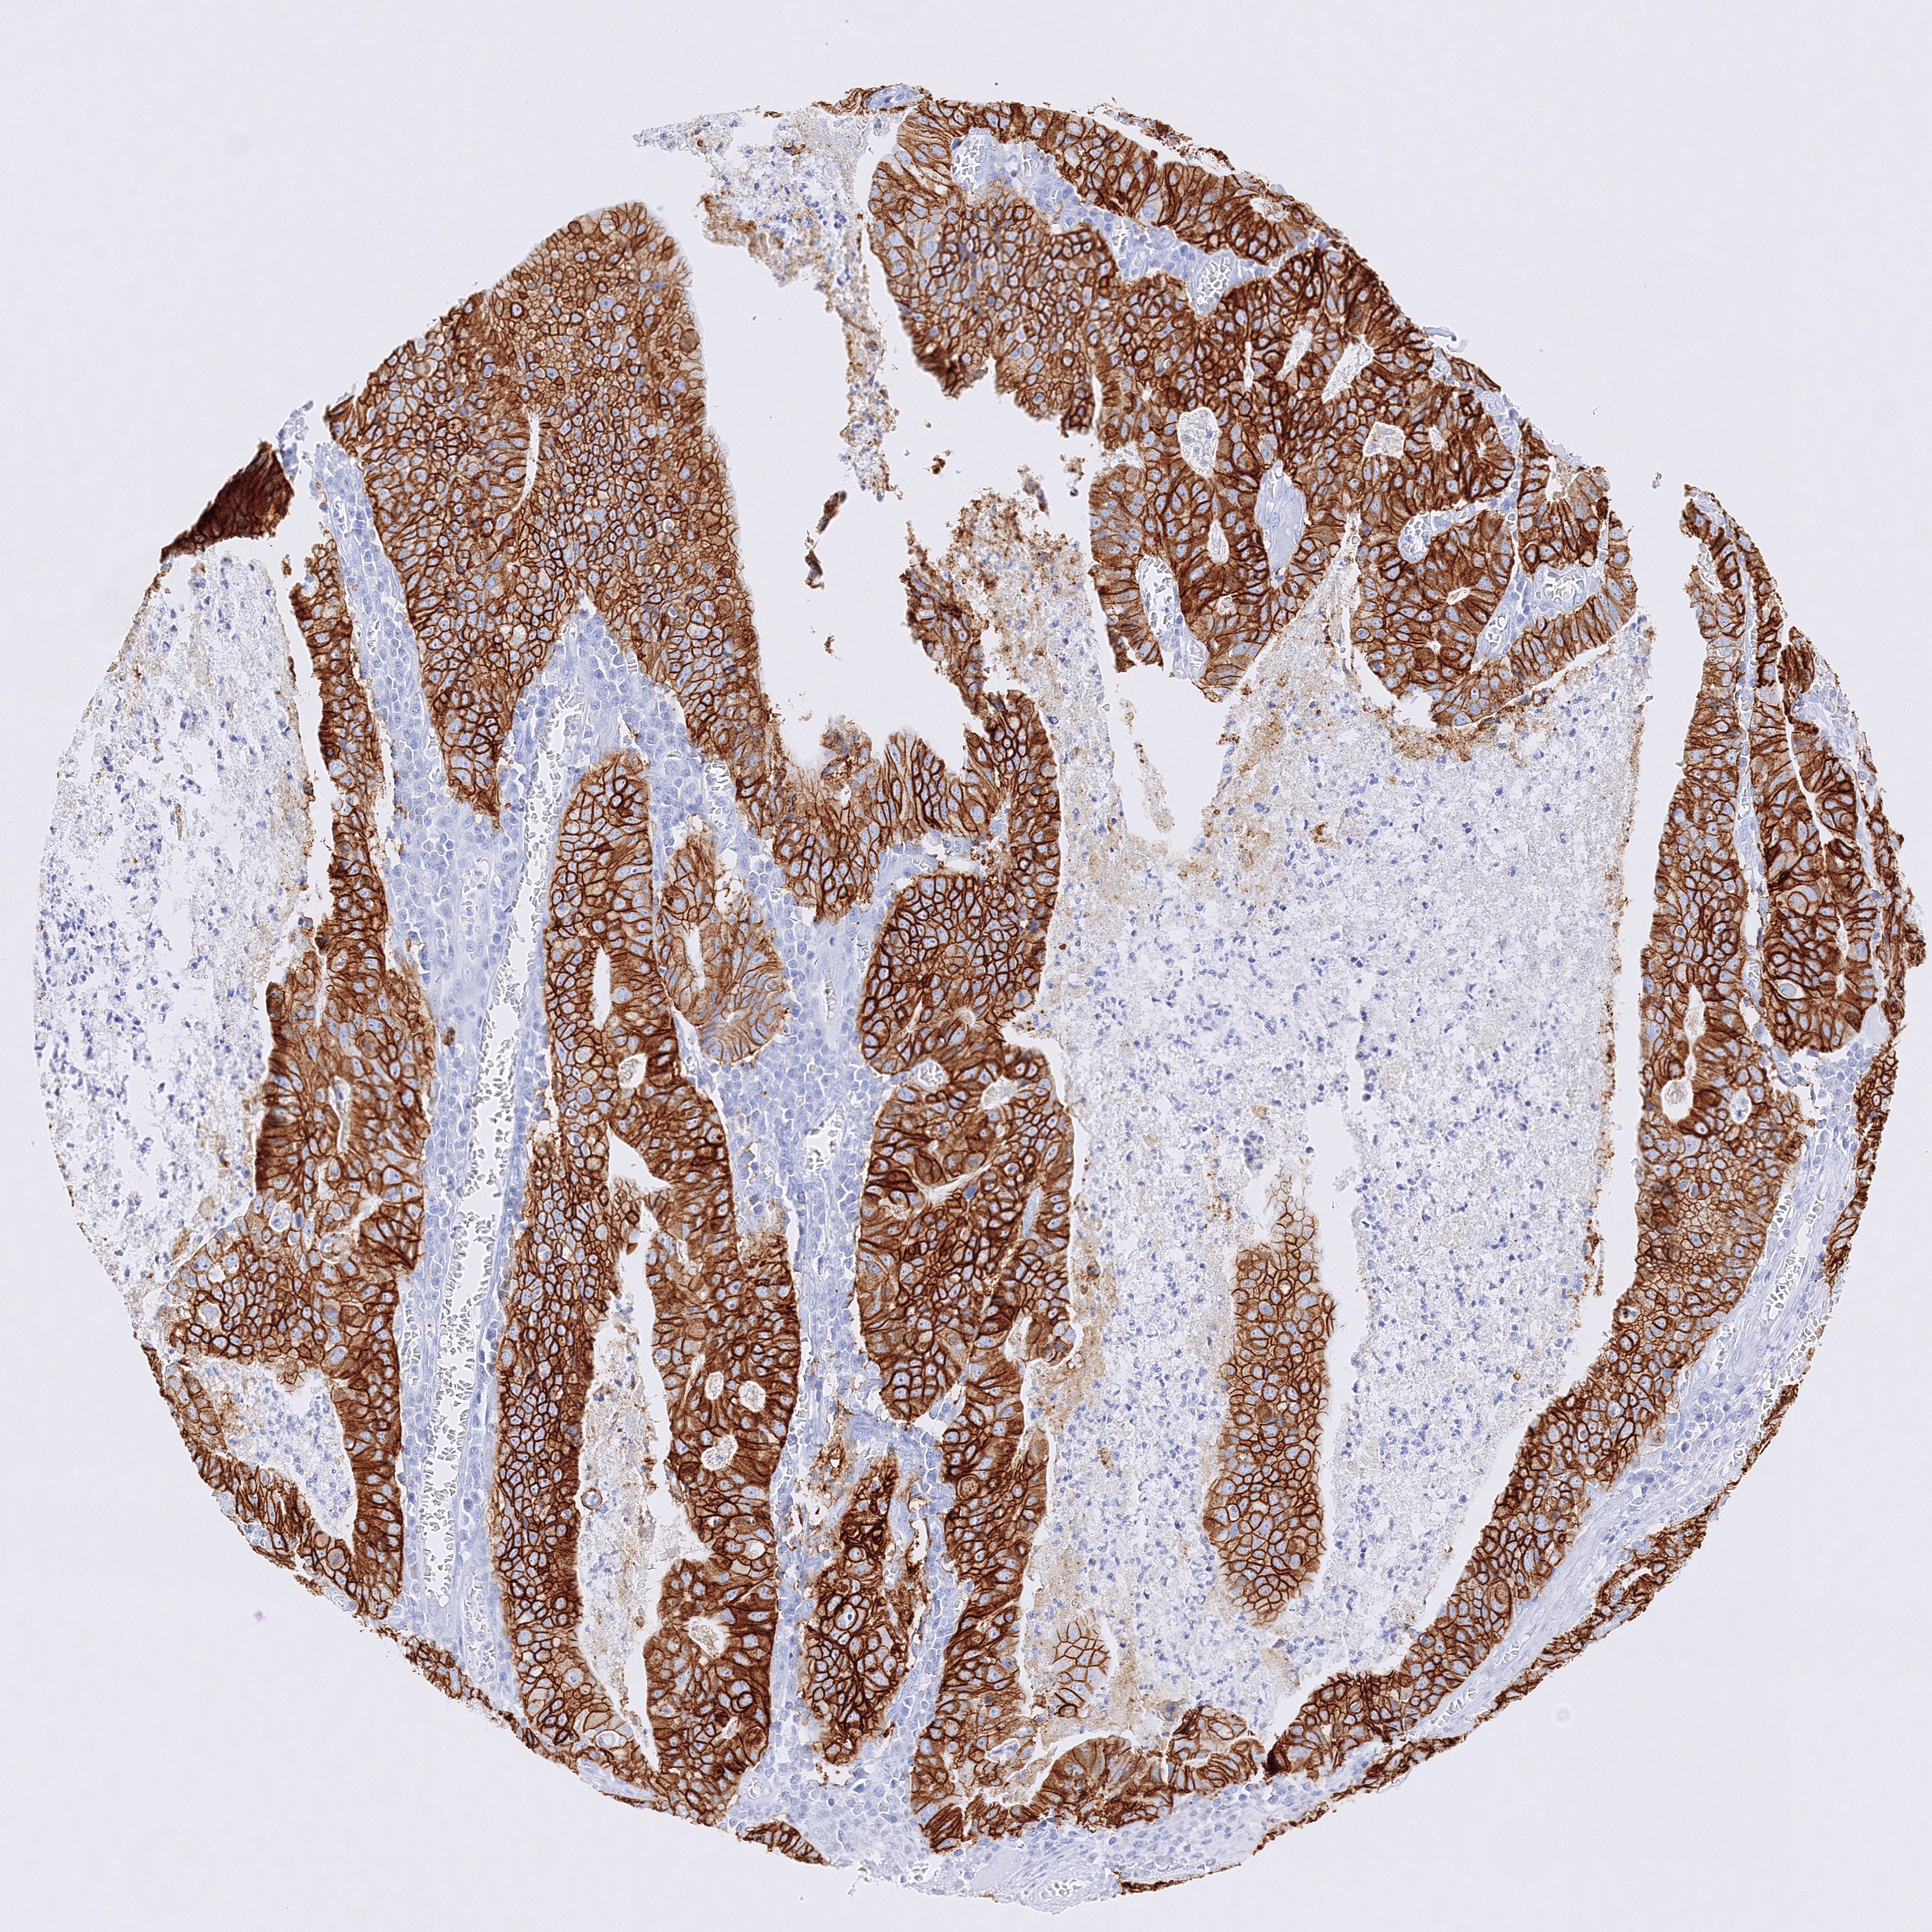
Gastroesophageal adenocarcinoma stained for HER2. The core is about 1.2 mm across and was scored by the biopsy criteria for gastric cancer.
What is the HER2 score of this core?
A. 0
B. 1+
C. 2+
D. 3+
D. 3+